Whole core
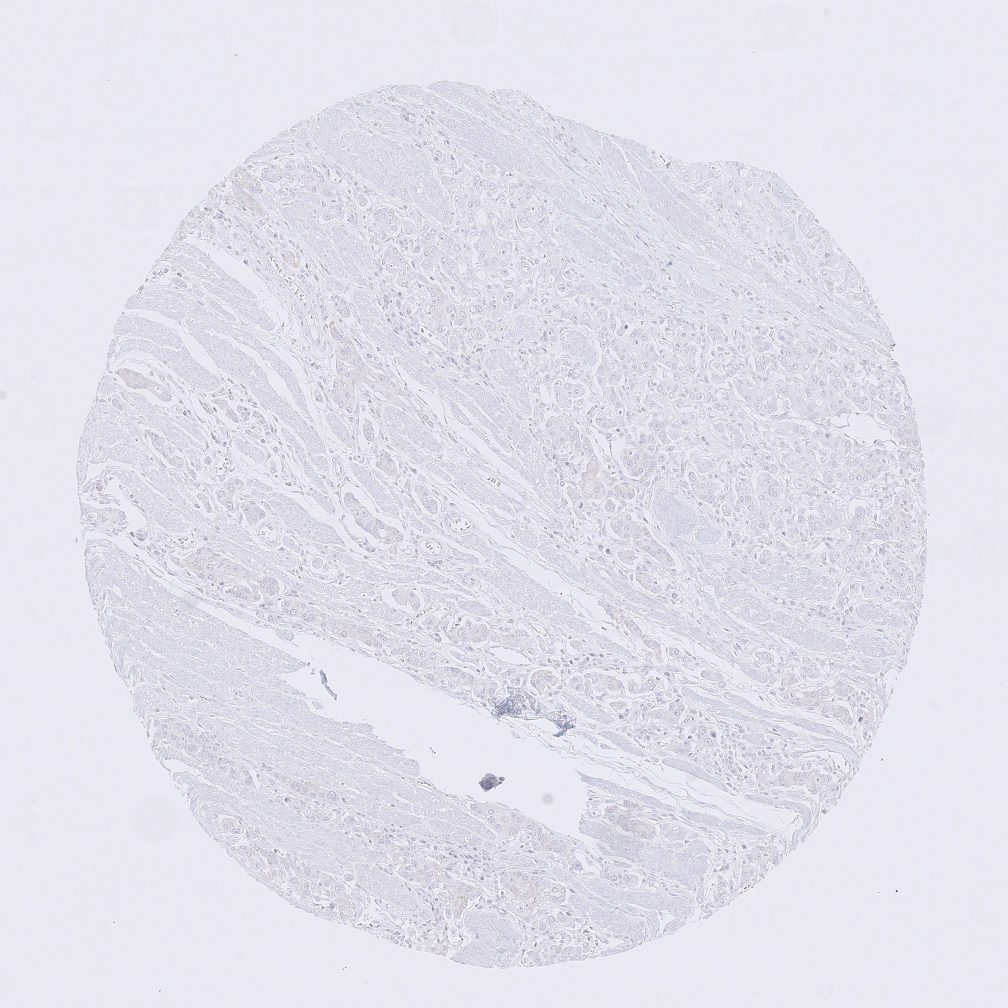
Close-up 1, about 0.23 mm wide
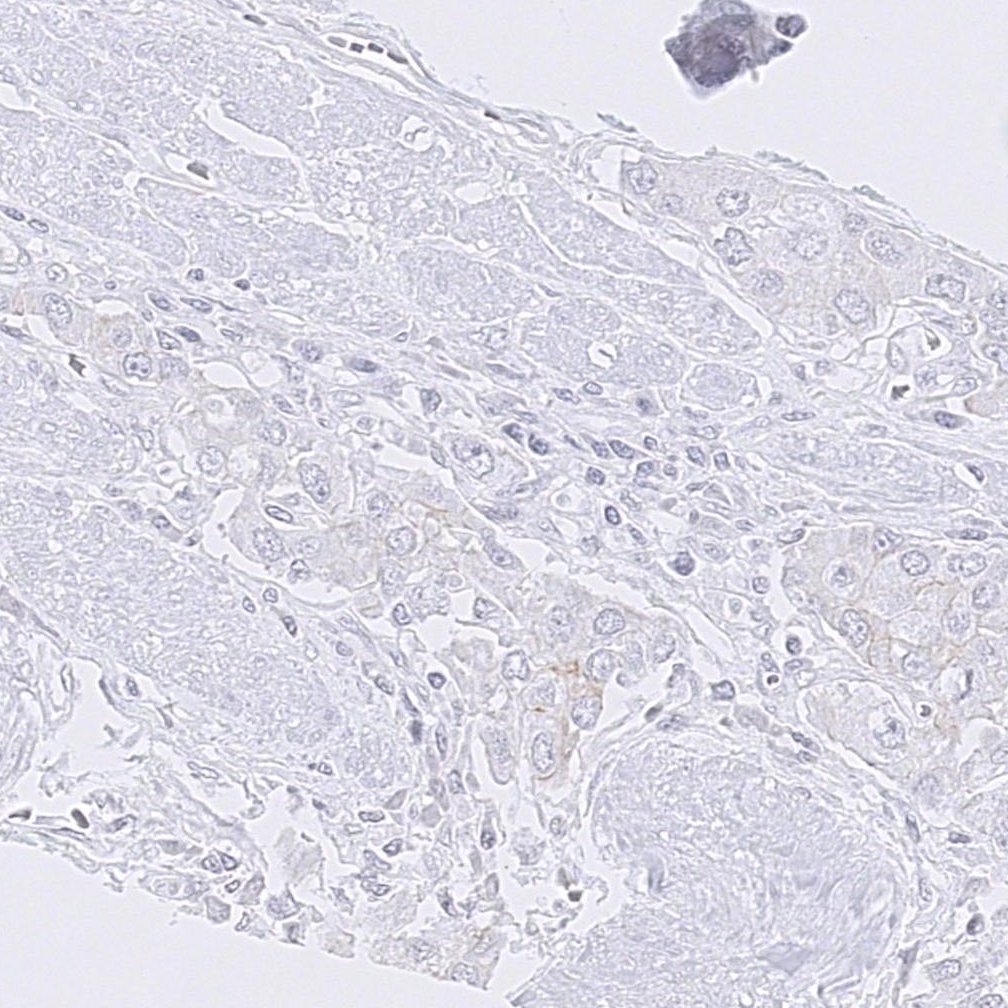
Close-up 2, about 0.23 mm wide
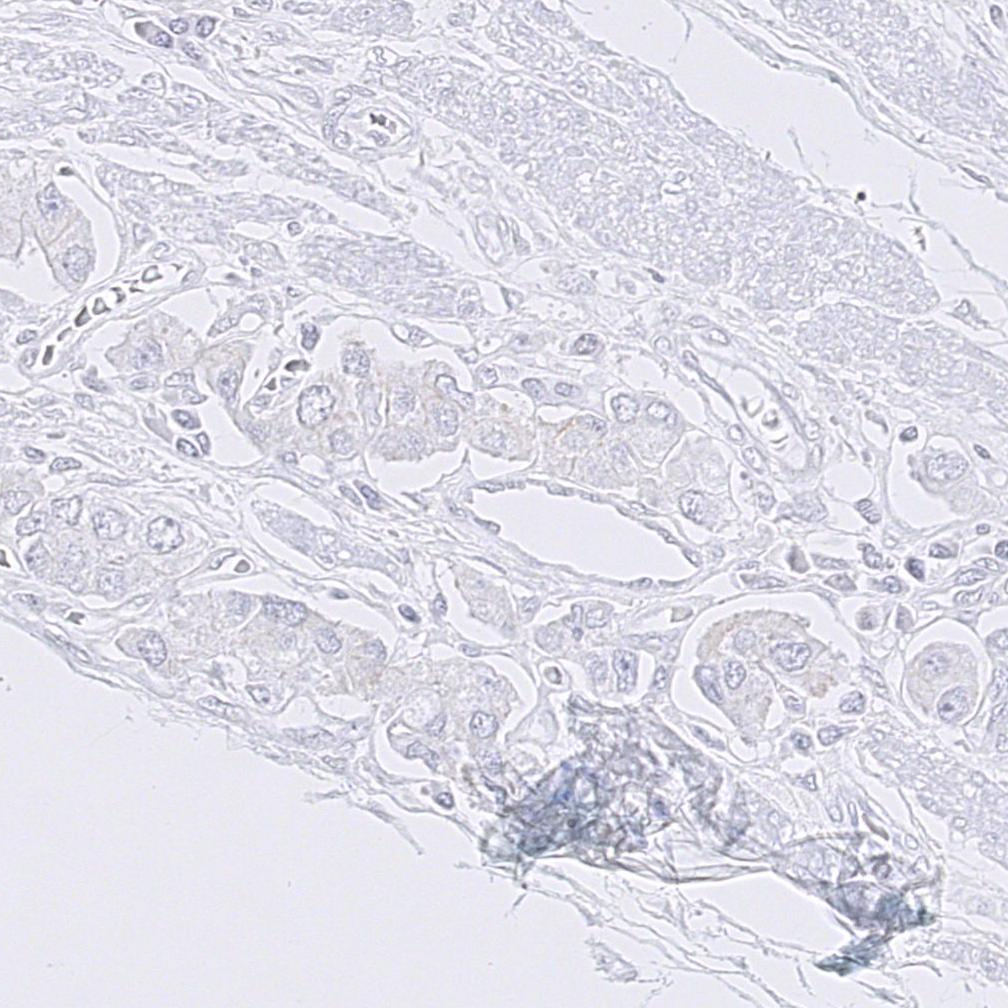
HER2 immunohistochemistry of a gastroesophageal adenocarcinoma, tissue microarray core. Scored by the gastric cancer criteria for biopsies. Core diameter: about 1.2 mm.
{"her2_ihc_score": "0", "interpretation": "negative"}